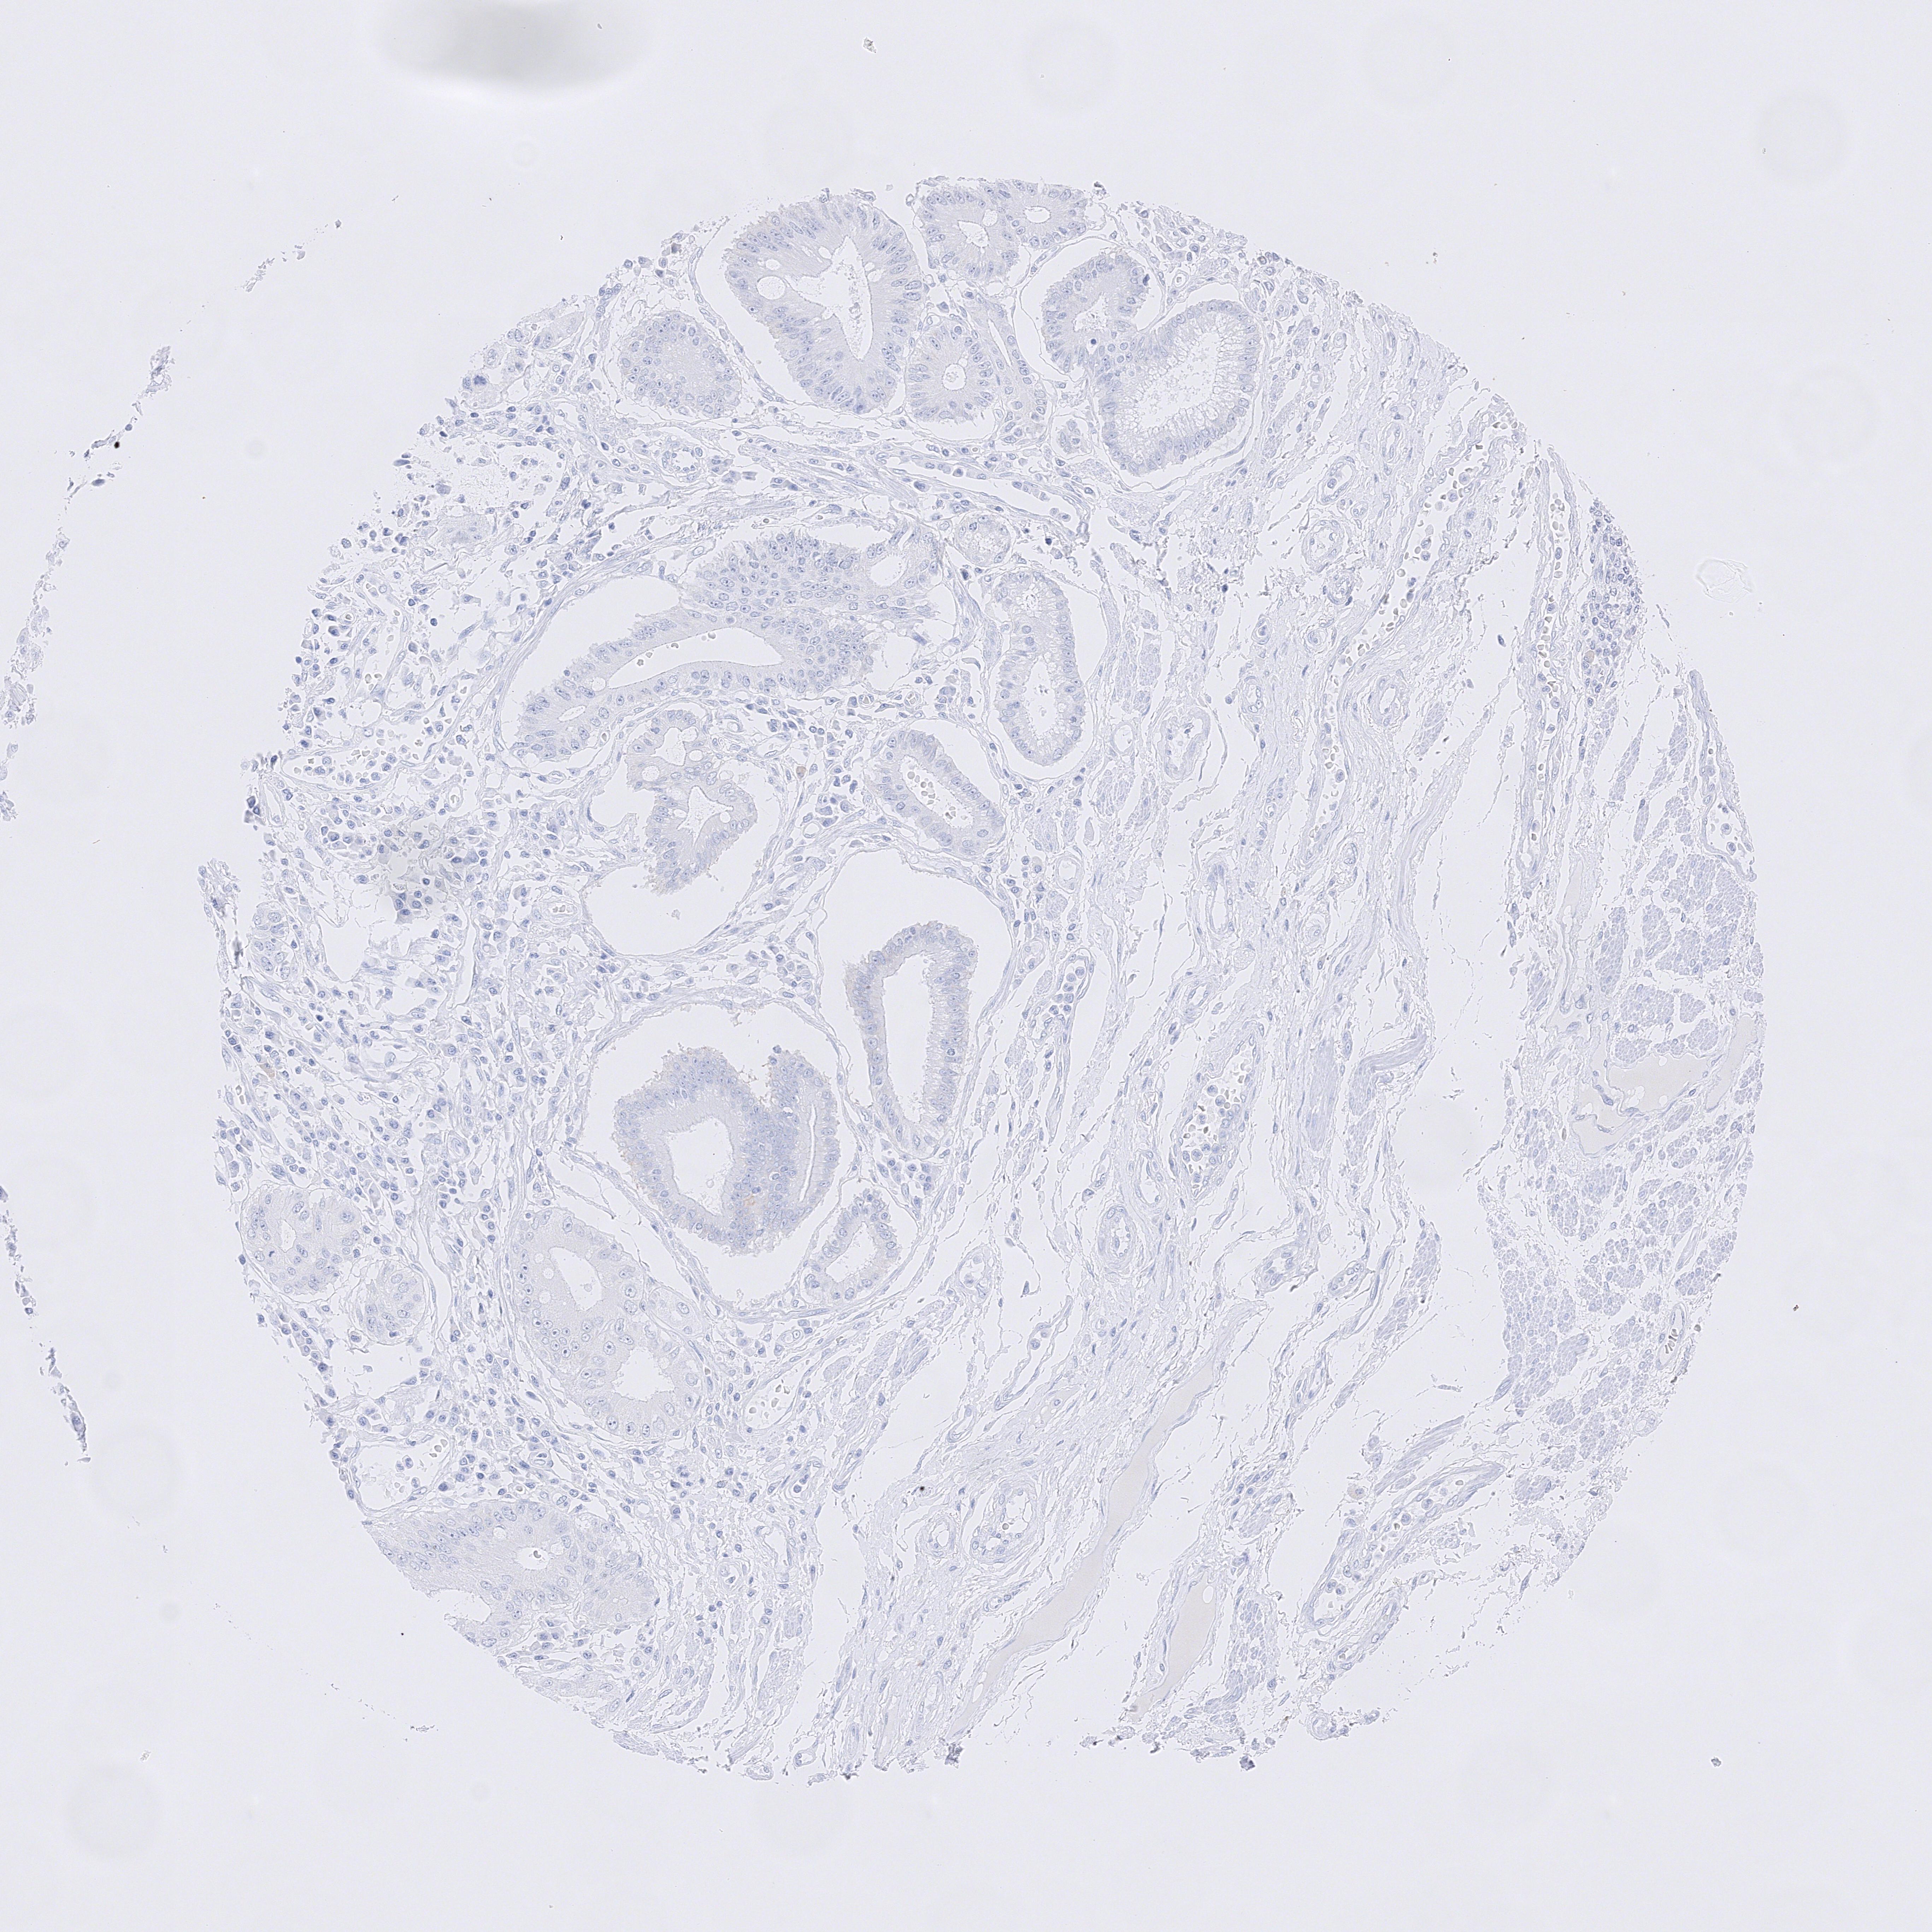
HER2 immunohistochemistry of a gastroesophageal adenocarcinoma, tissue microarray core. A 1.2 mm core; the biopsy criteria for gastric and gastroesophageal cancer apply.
HER2 status: negative